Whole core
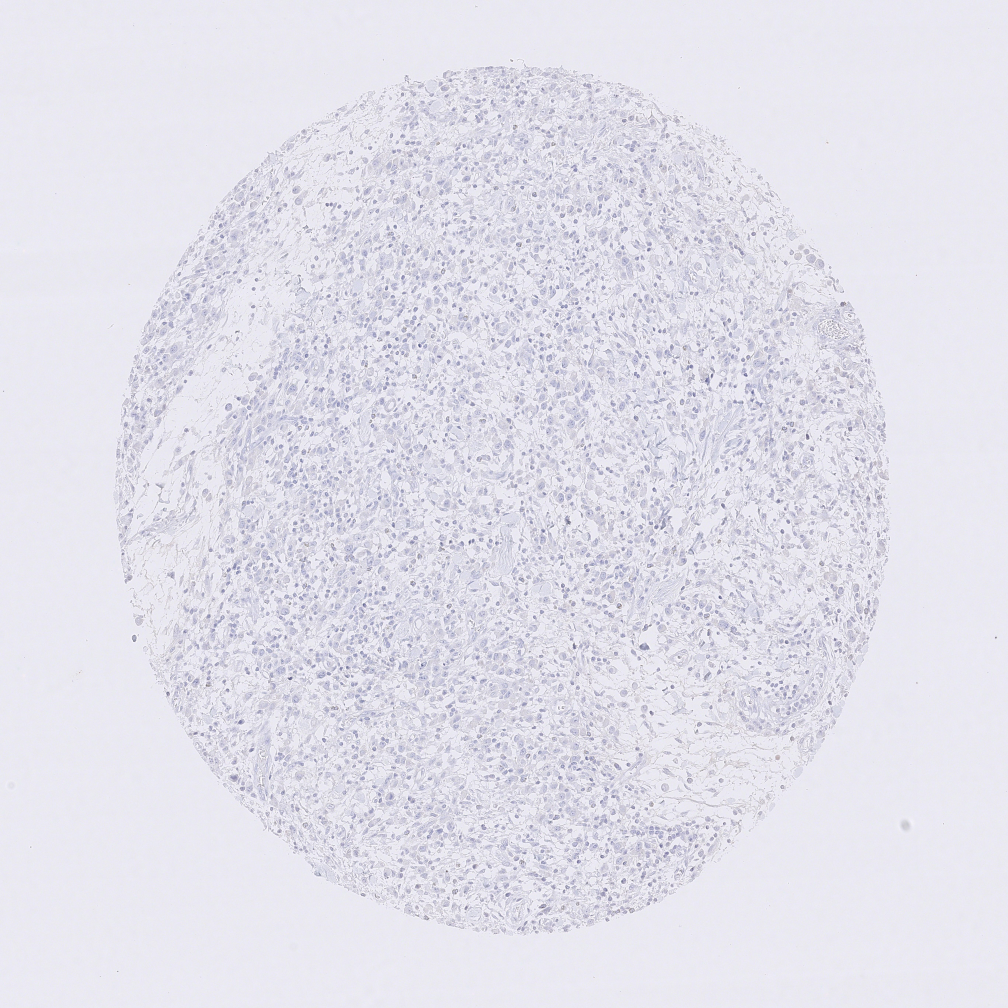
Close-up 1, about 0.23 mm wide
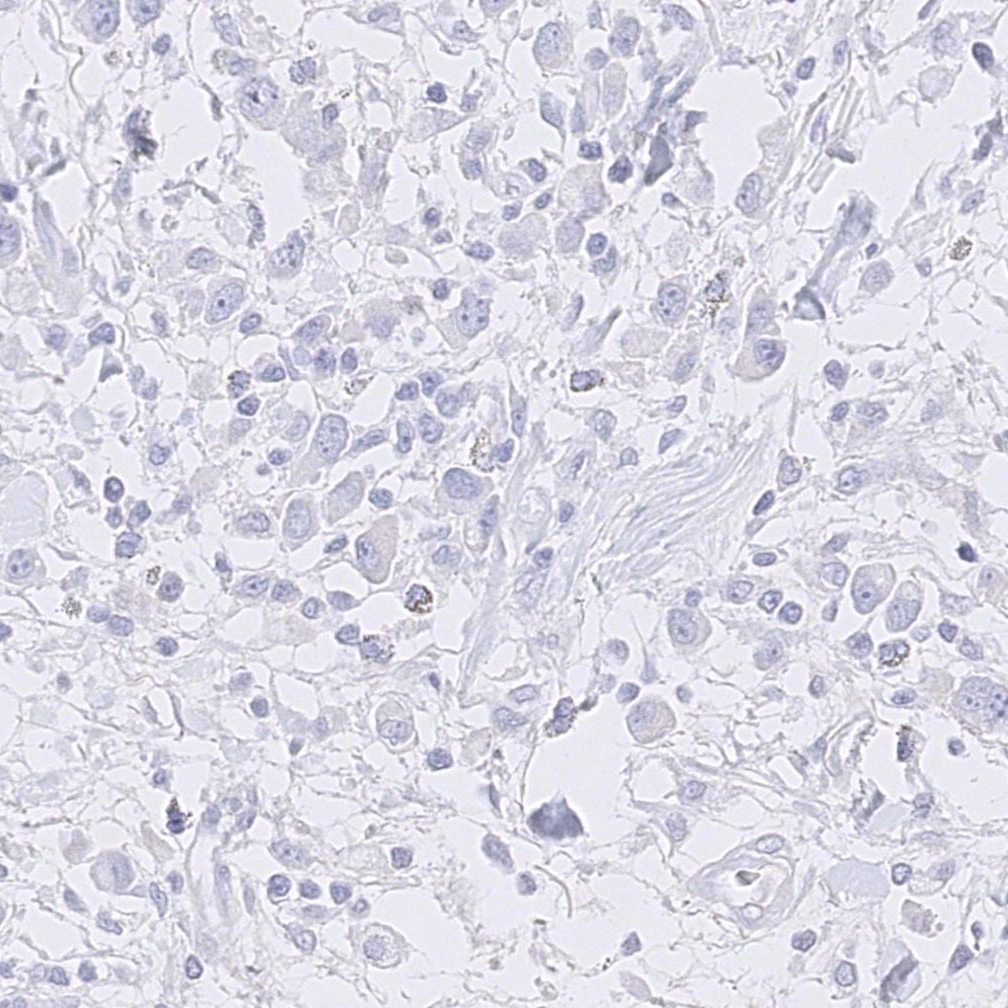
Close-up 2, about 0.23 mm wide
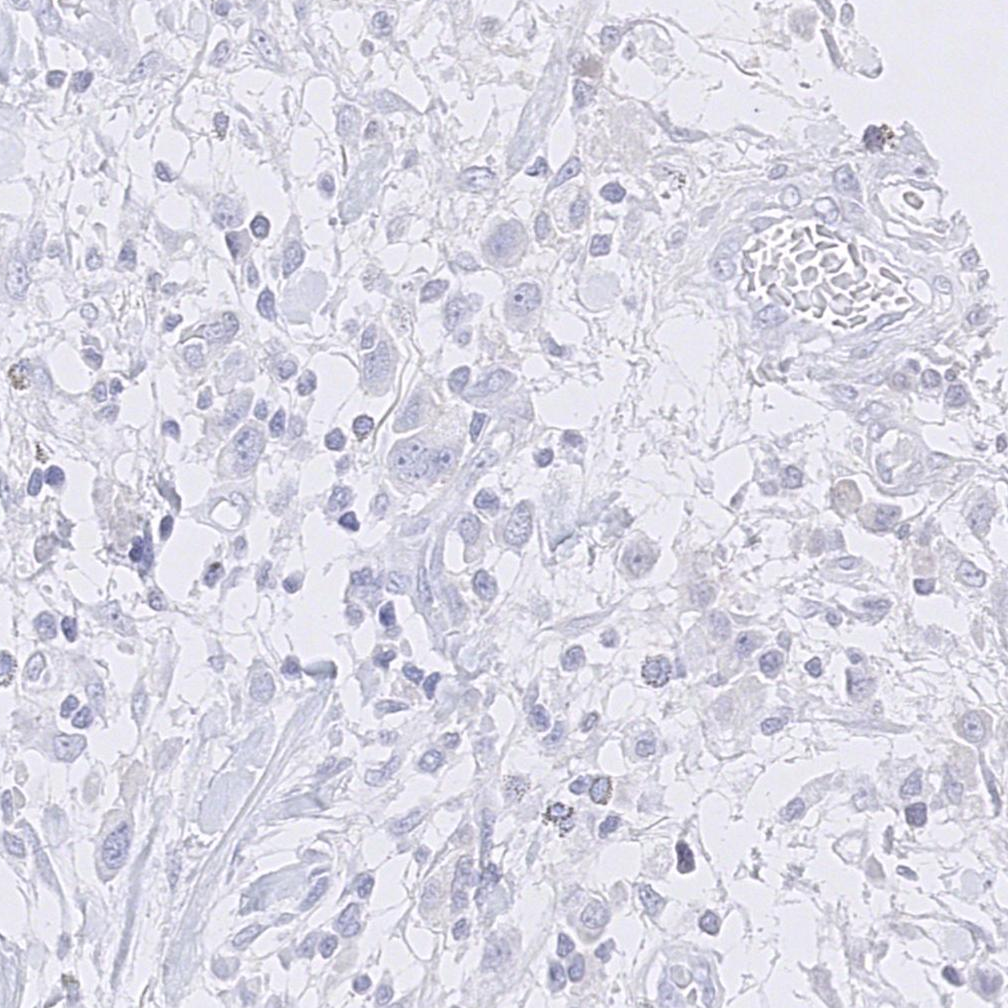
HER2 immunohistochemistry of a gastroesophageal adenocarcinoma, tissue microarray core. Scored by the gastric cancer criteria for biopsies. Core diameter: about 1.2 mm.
{"her2_score": "0", "interpretation": "negative"}